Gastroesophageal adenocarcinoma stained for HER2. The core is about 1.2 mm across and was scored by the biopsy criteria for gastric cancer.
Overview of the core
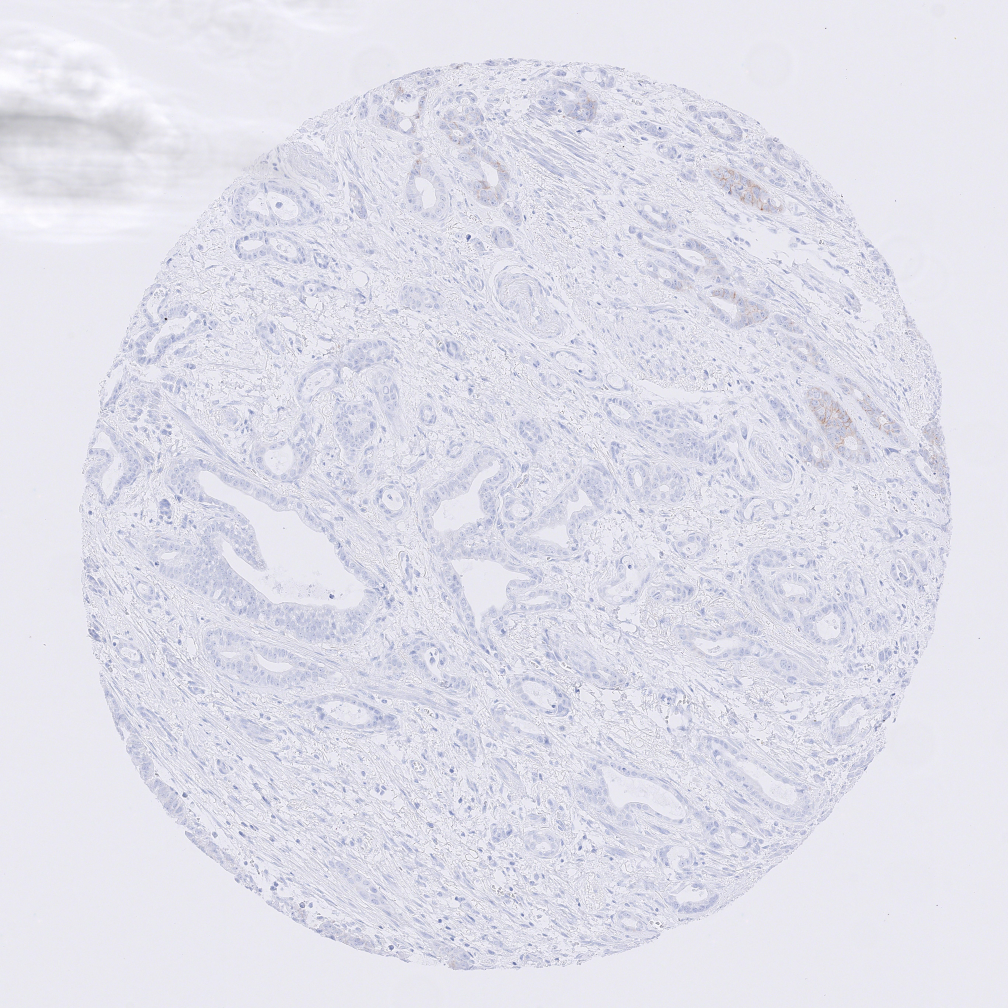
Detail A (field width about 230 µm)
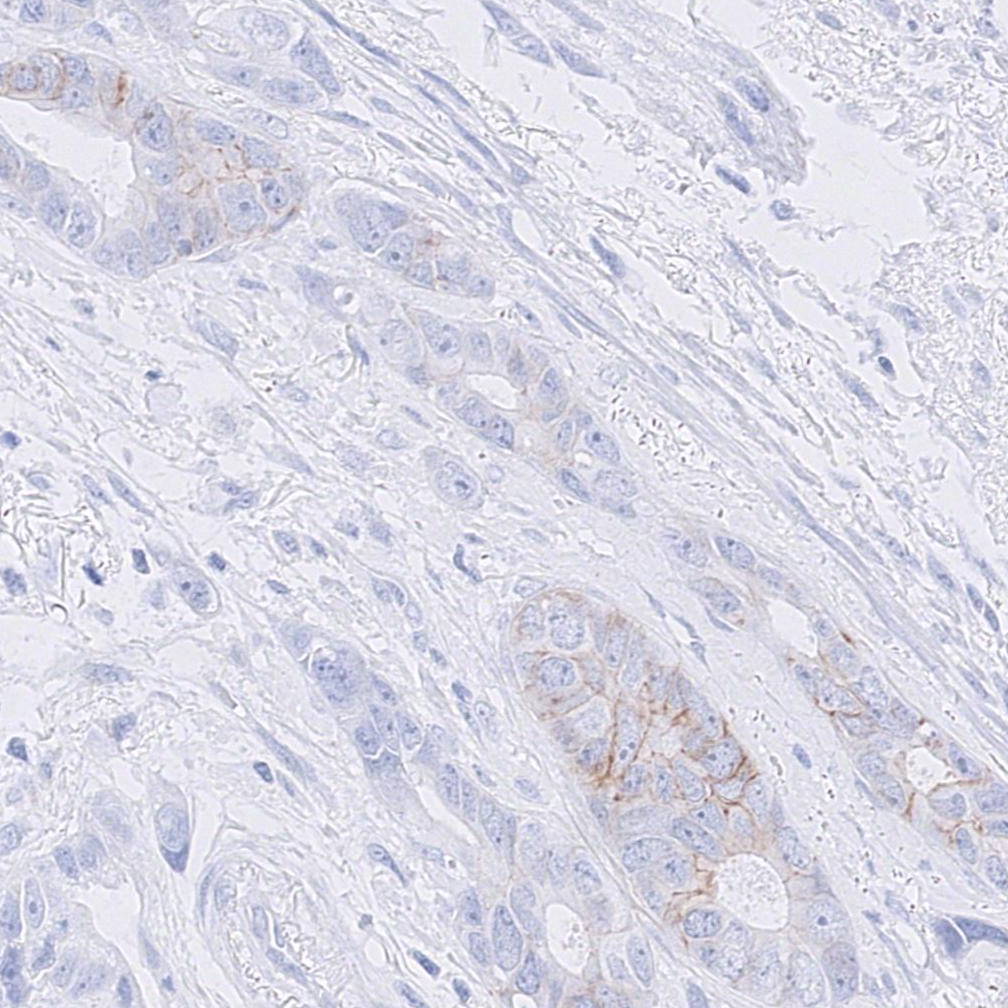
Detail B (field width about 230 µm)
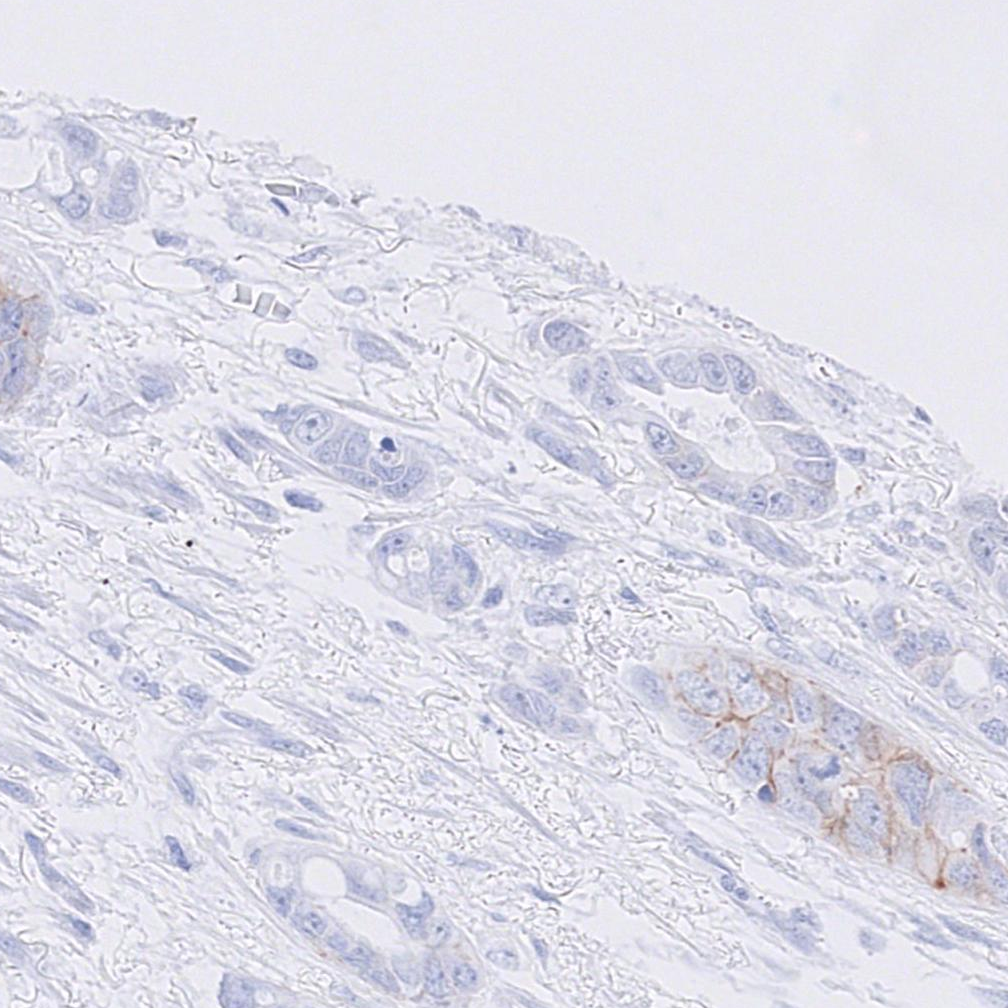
{"her2_ihc_score": "0", "interpretation": "negative"}